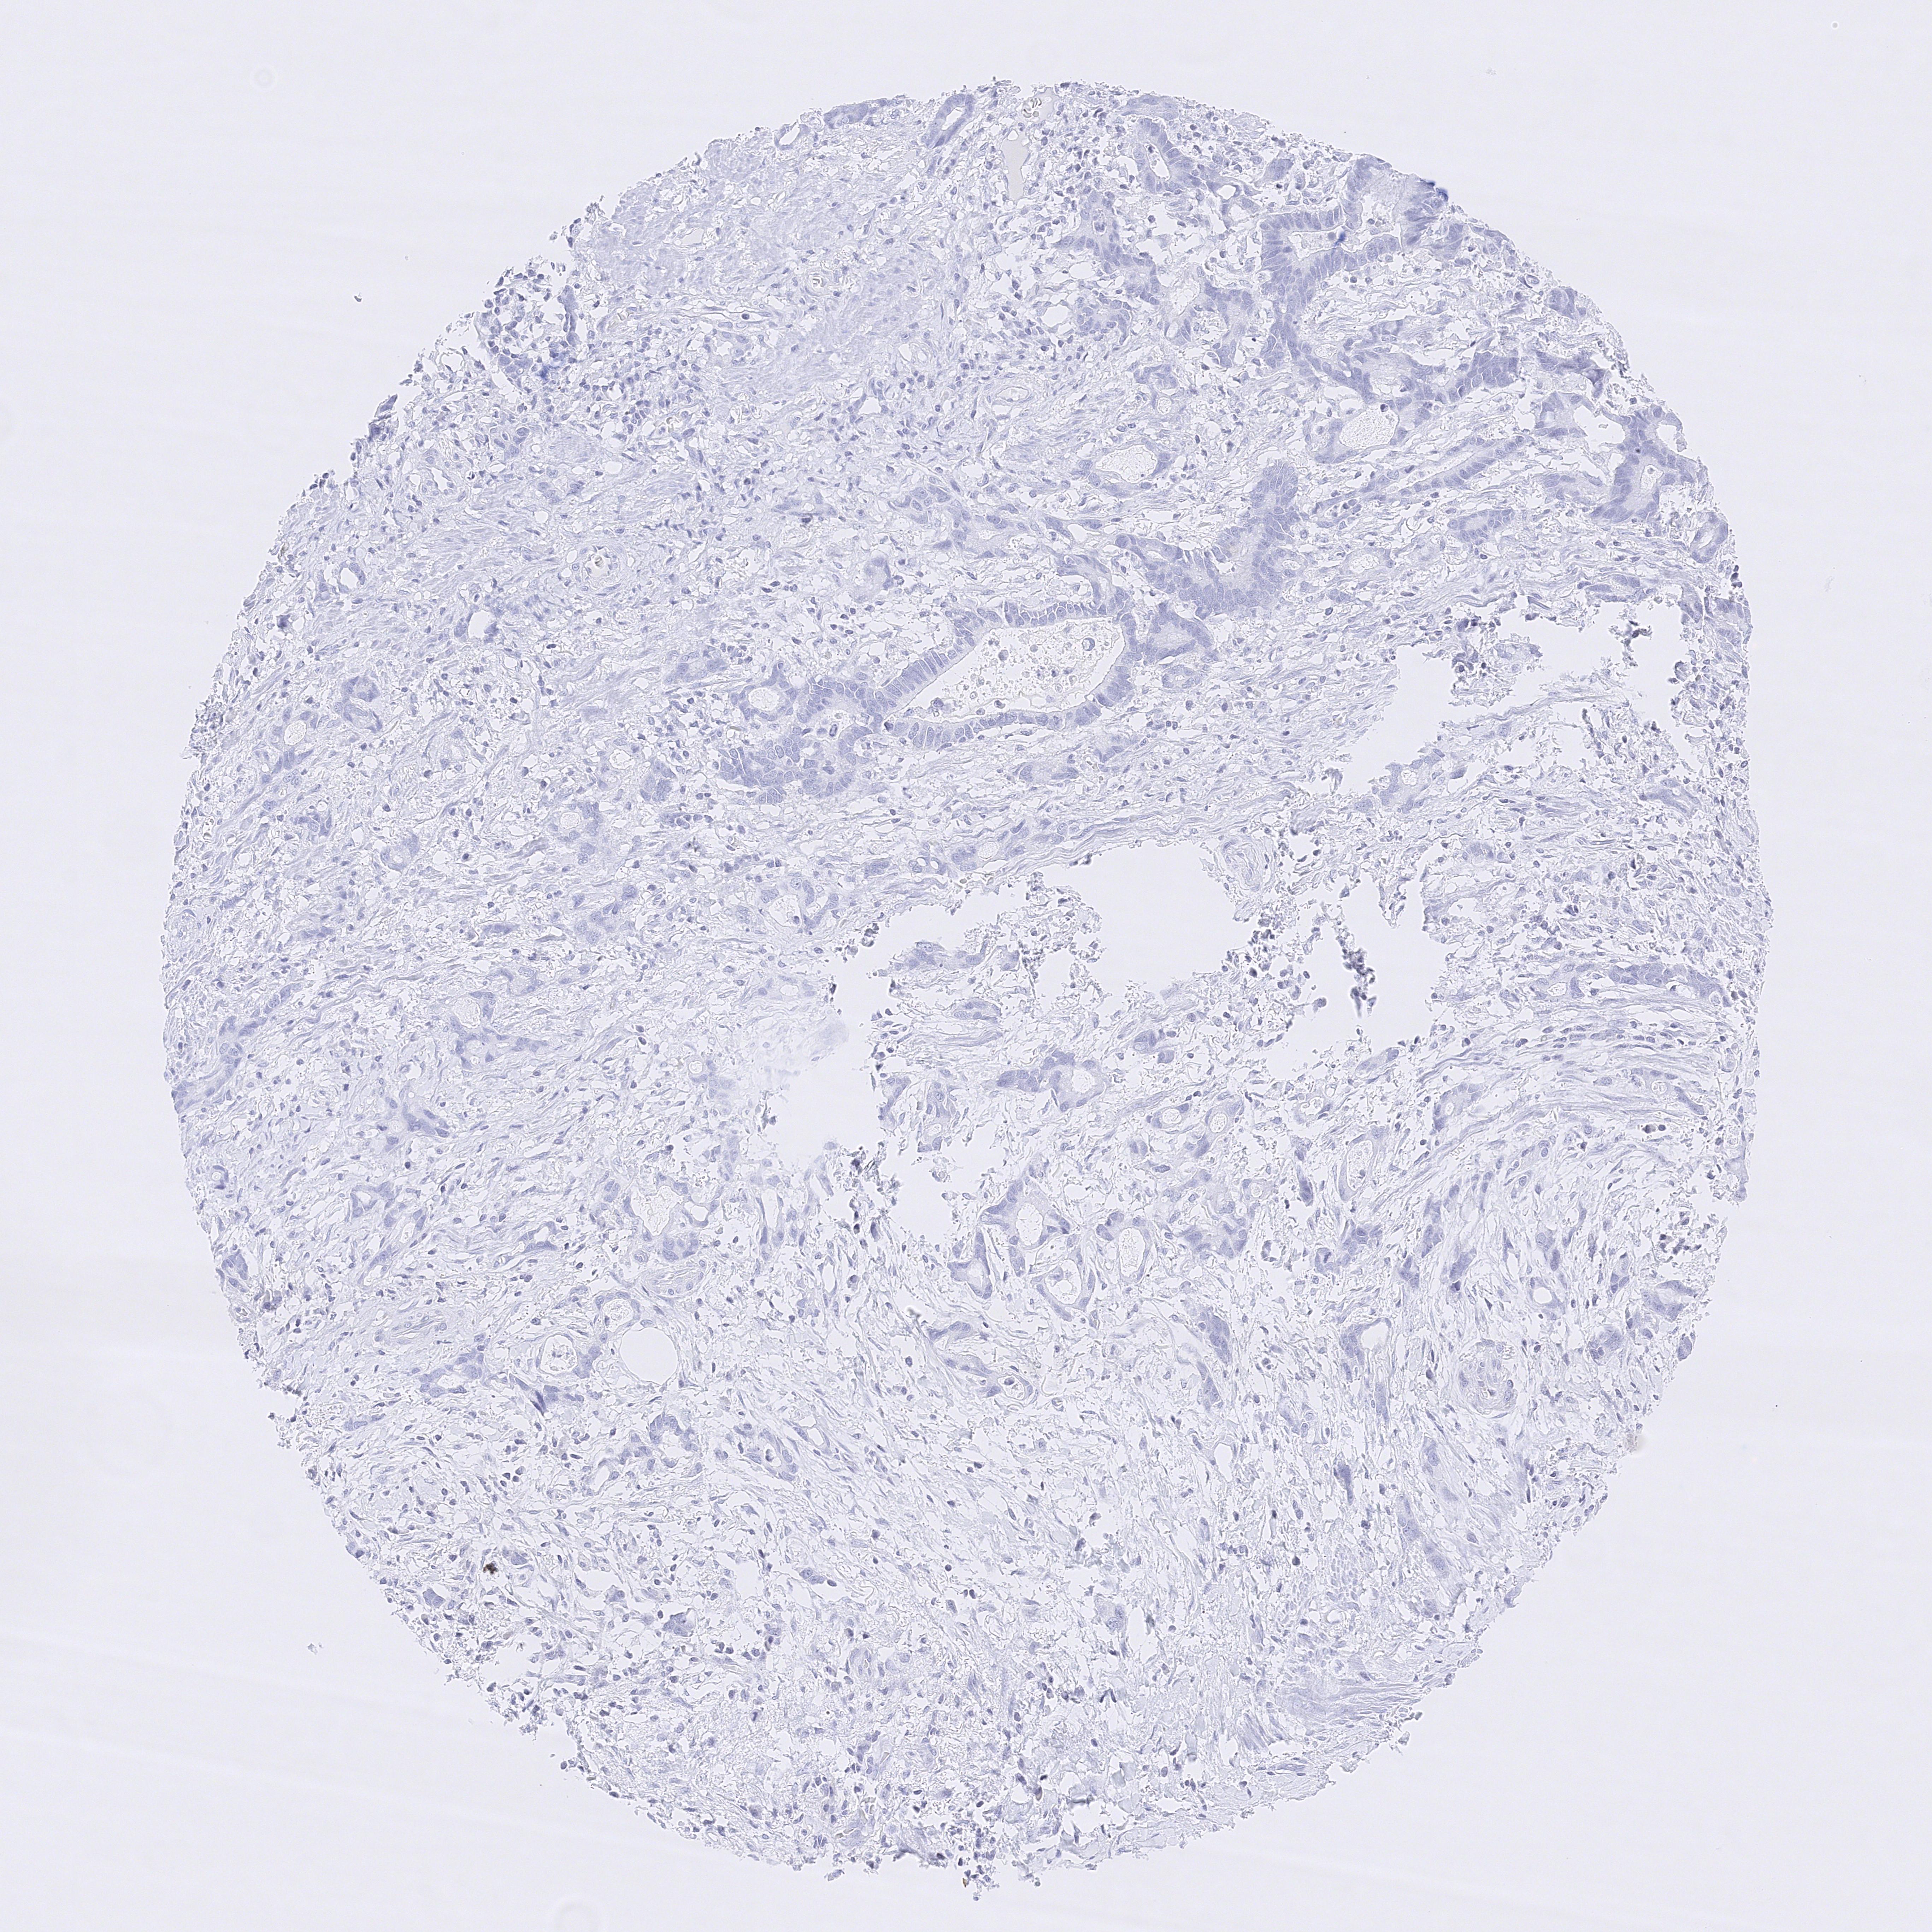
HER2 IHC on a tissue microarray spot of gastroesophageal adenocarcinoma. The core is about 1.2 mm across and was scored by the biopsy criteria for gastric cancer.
HER2 score: 0
Interpretation: negative